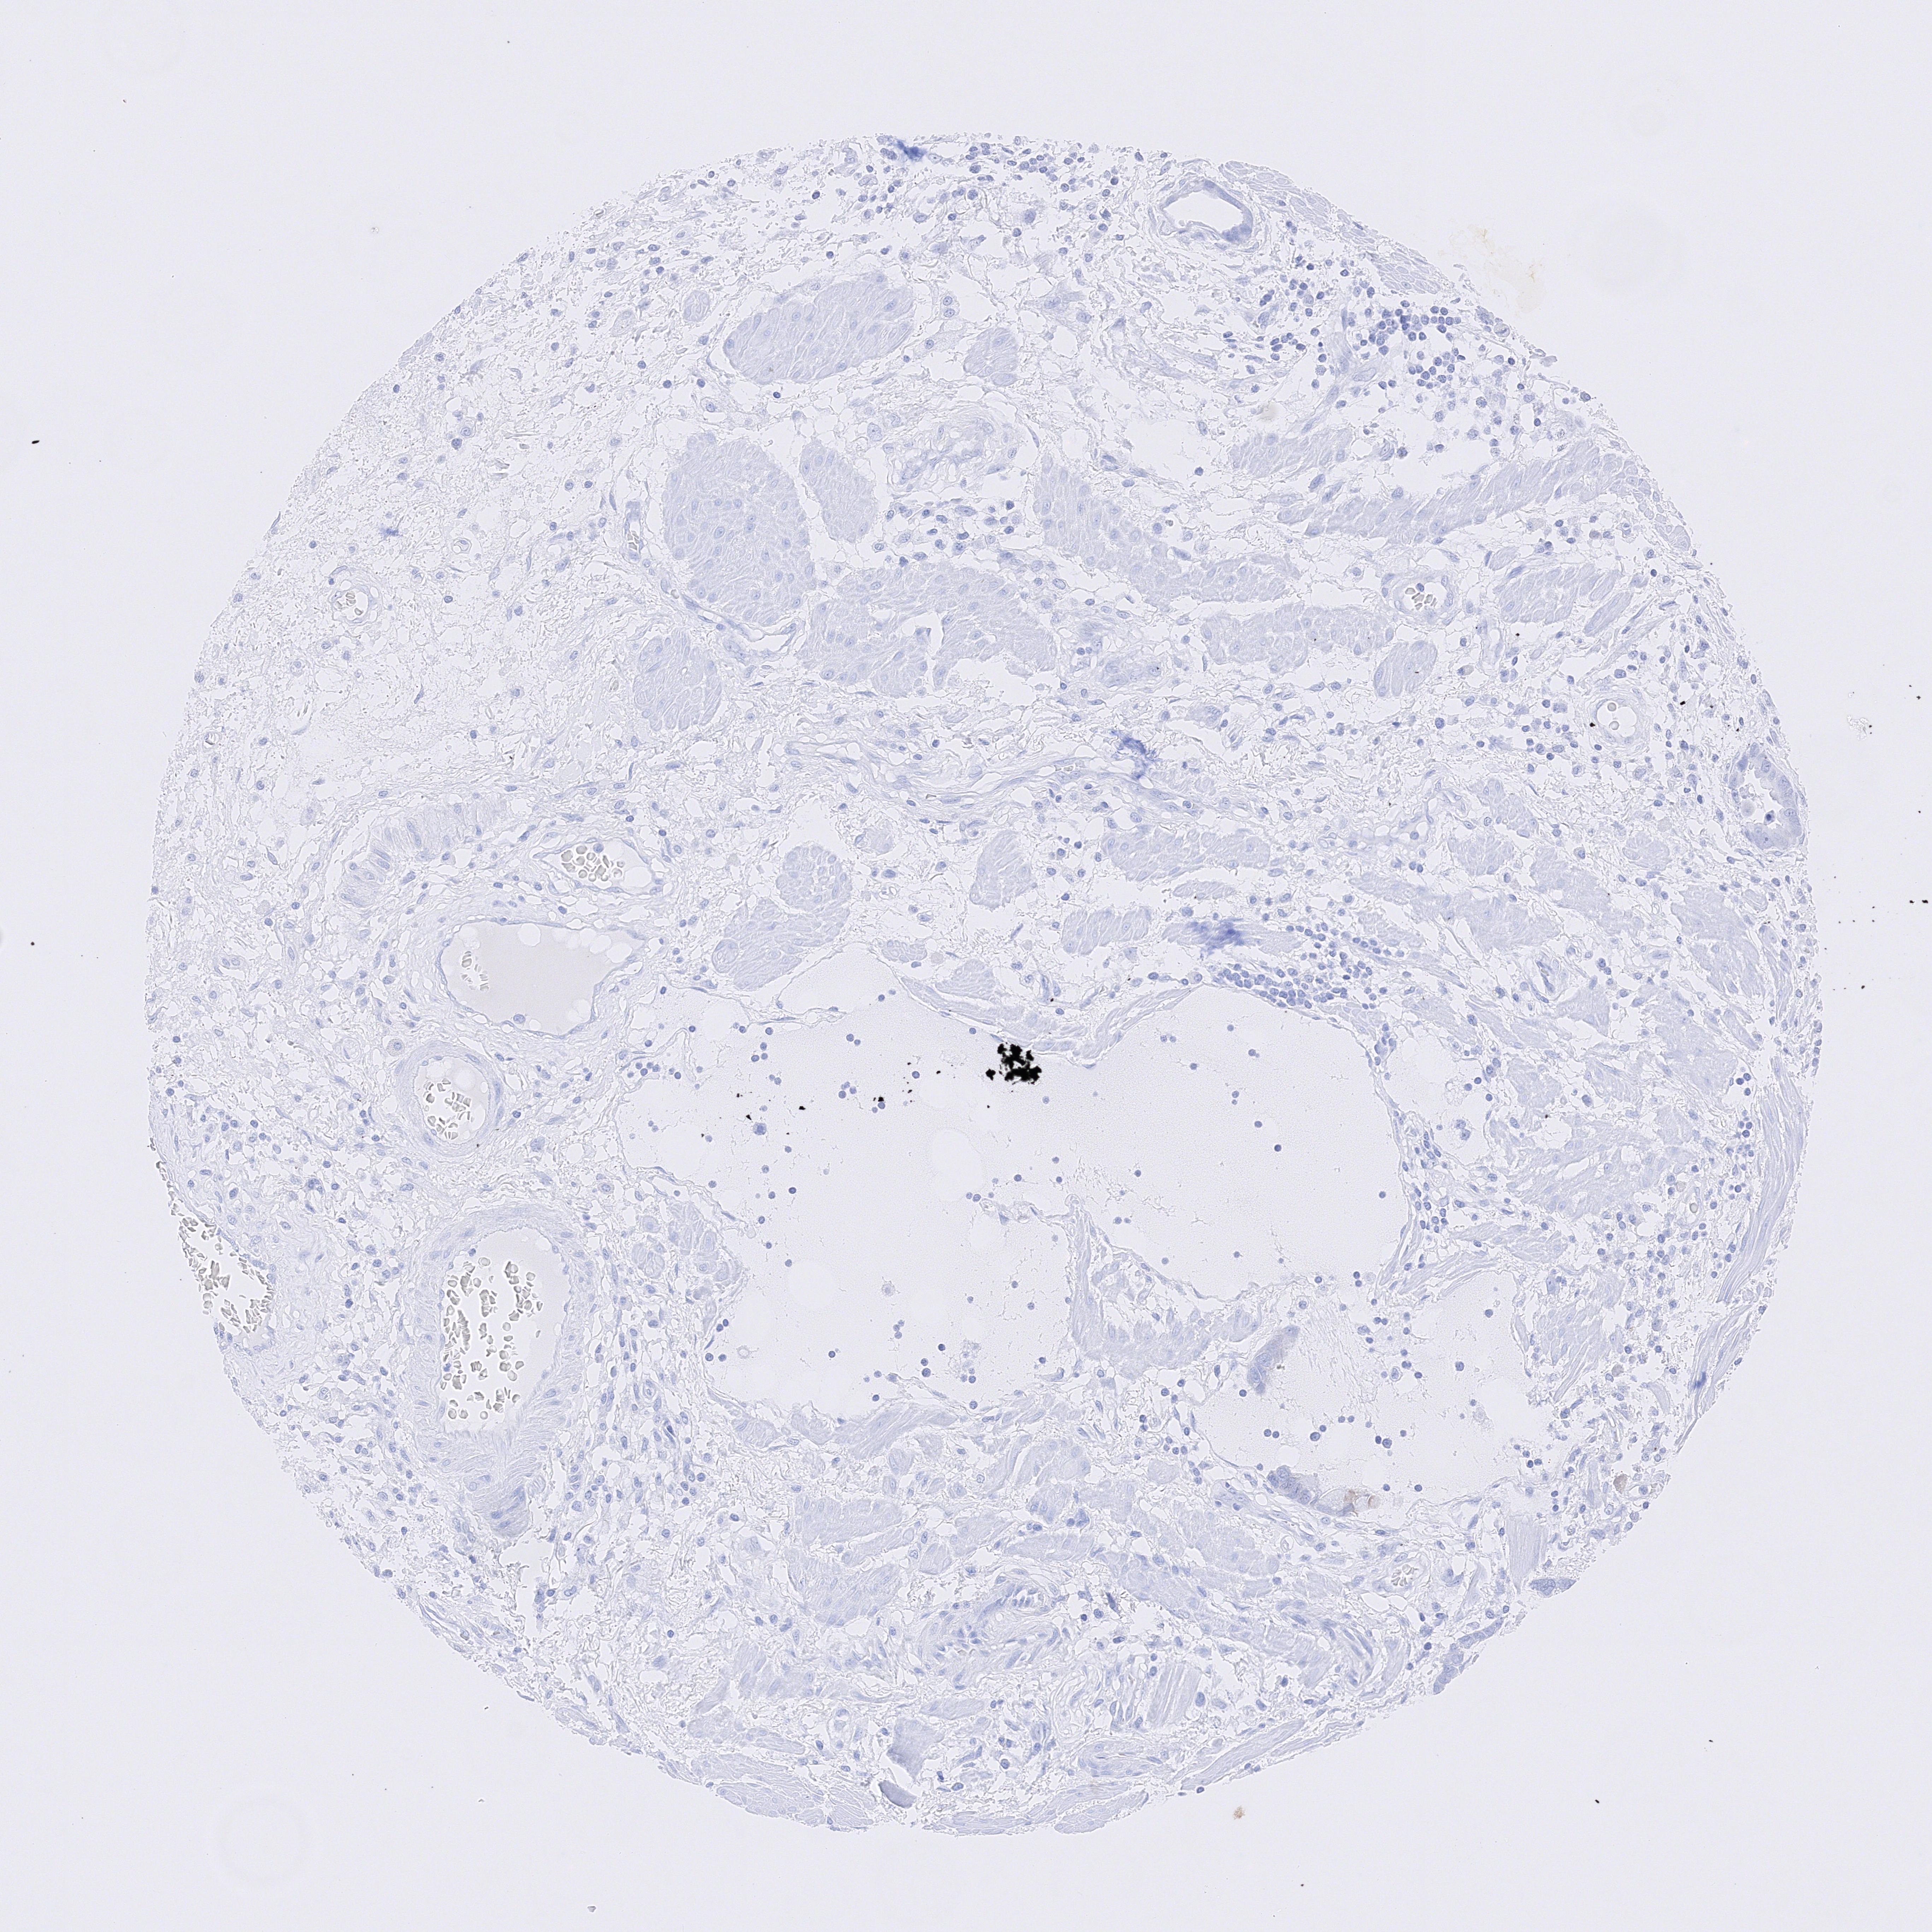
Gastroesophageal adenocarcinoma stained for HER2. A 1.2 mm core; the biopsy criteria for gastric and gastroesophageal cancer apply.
Negative for HER2 by immunohistochemistry (score 0).